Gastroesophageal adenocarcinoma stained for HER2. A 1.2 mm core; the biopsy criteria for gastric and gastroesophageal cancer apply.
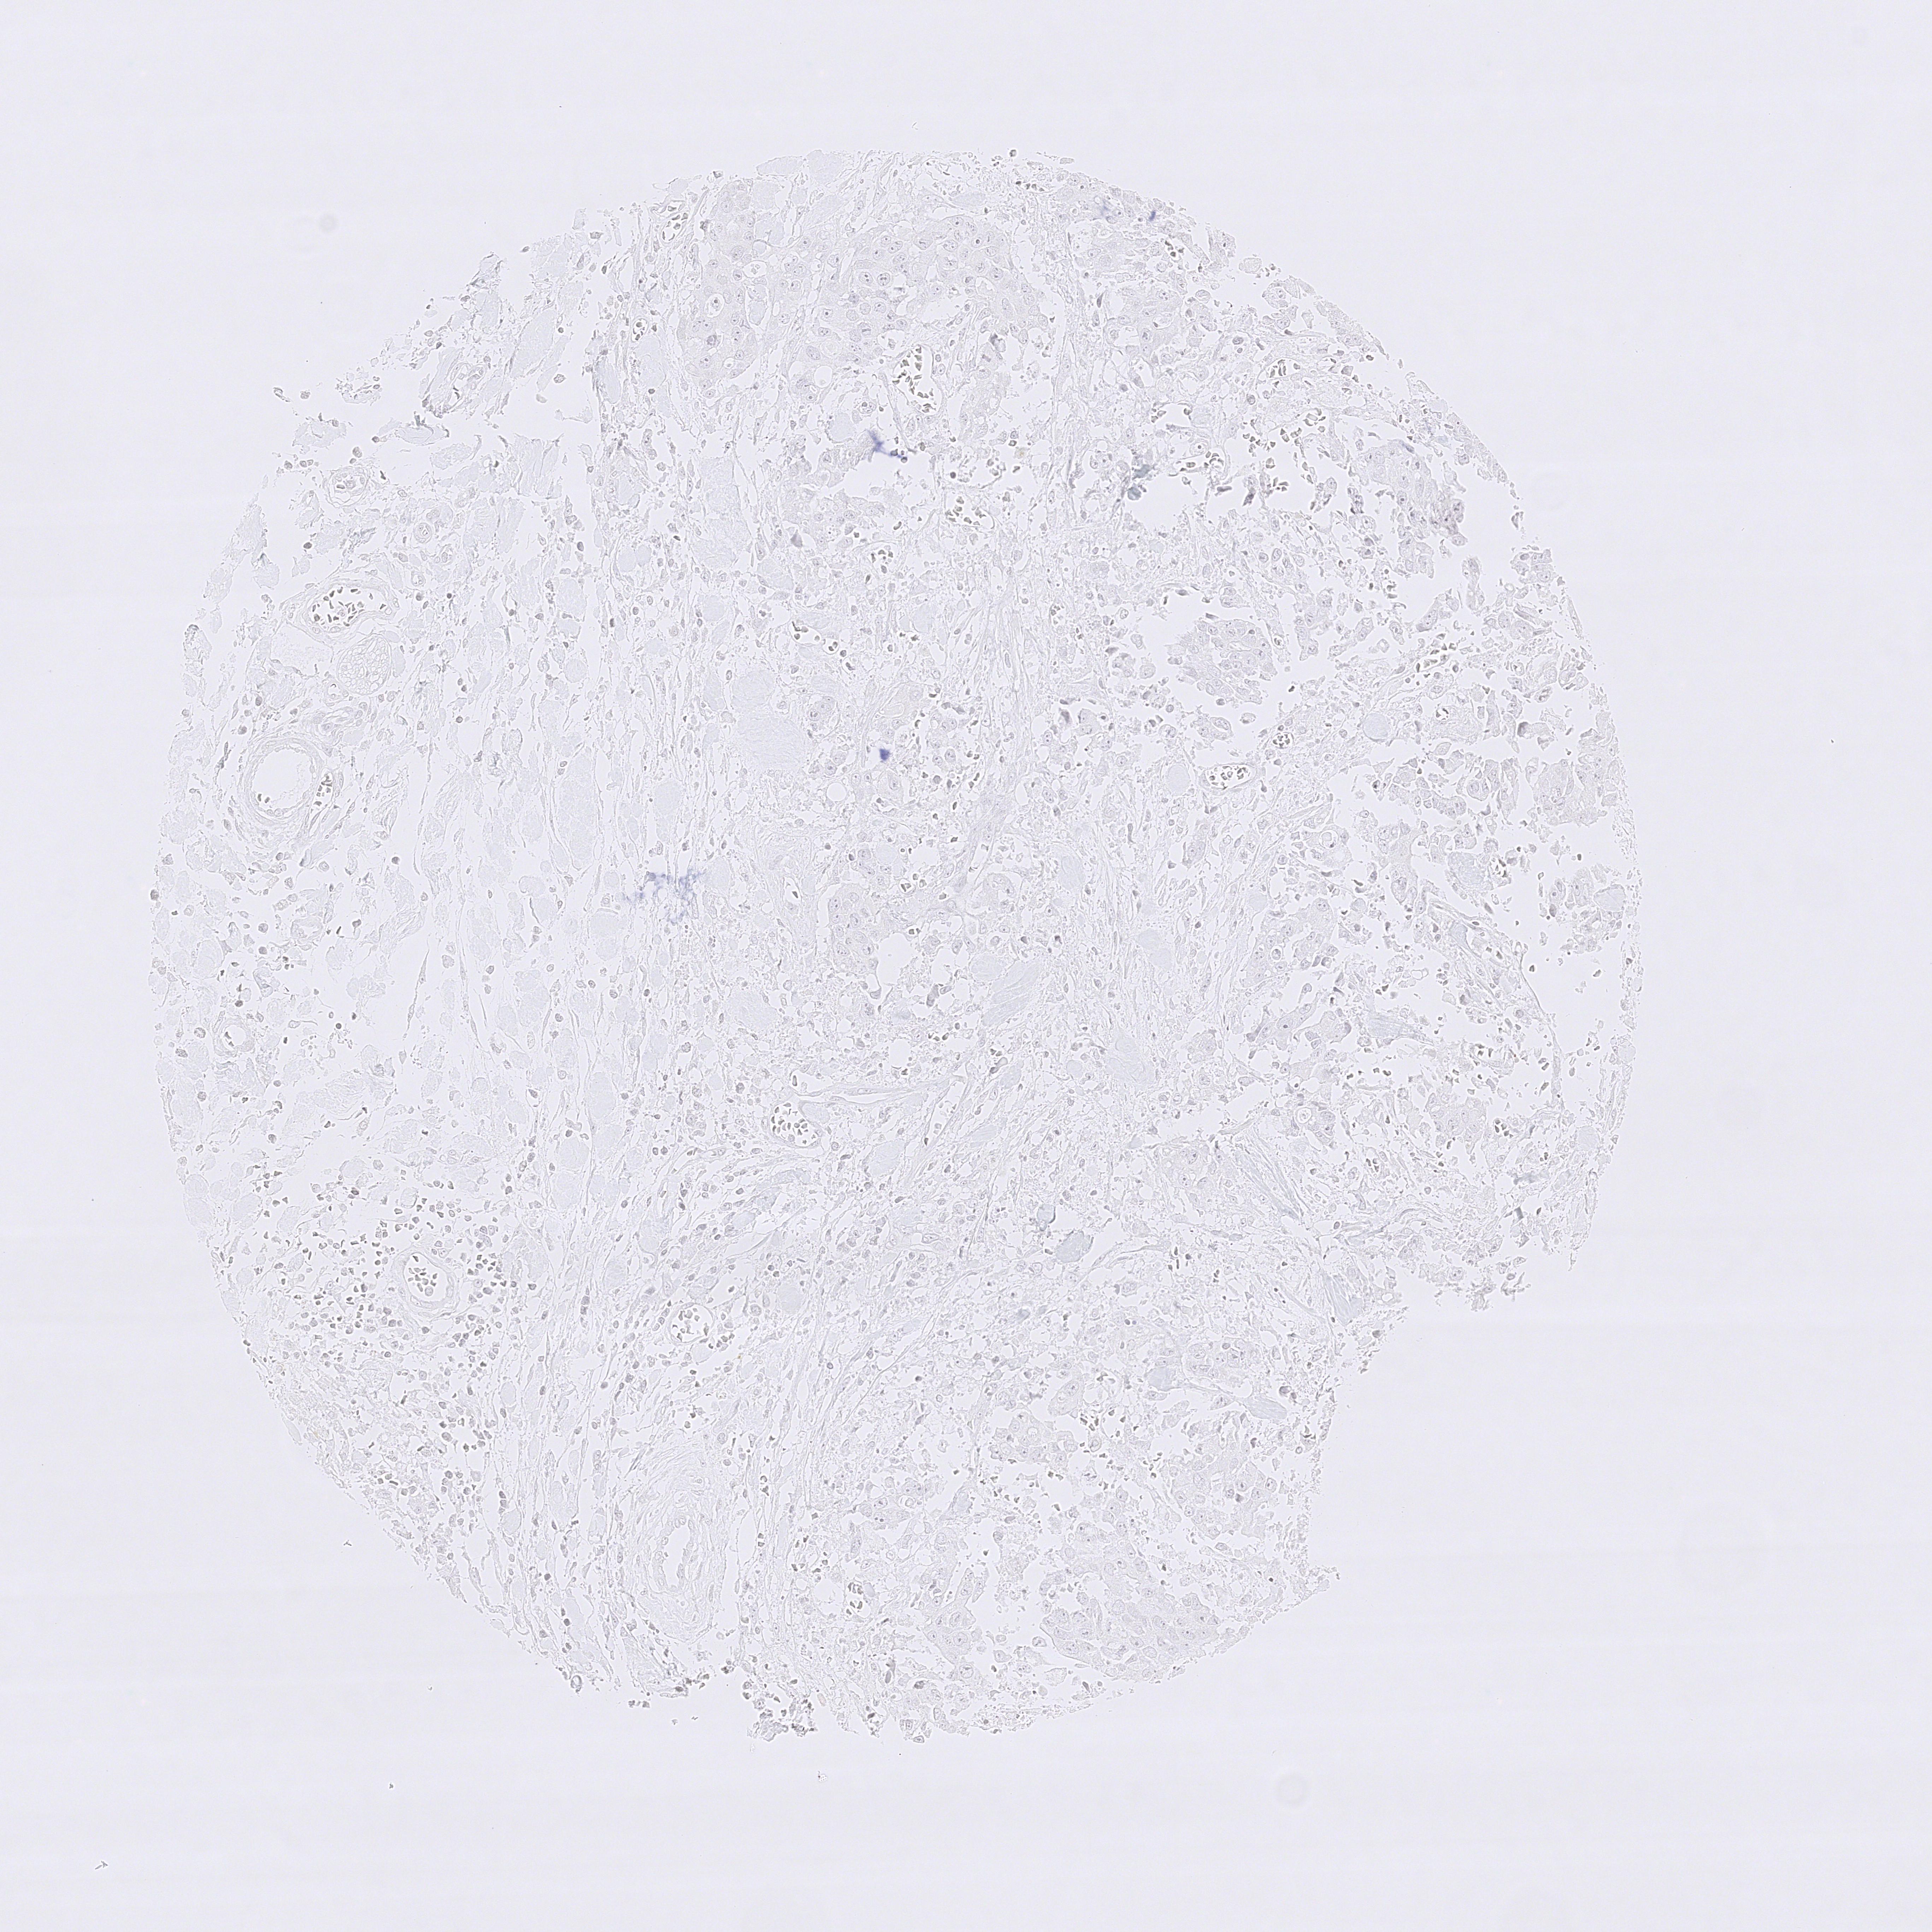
IHC score: 0
Interpretation: negative